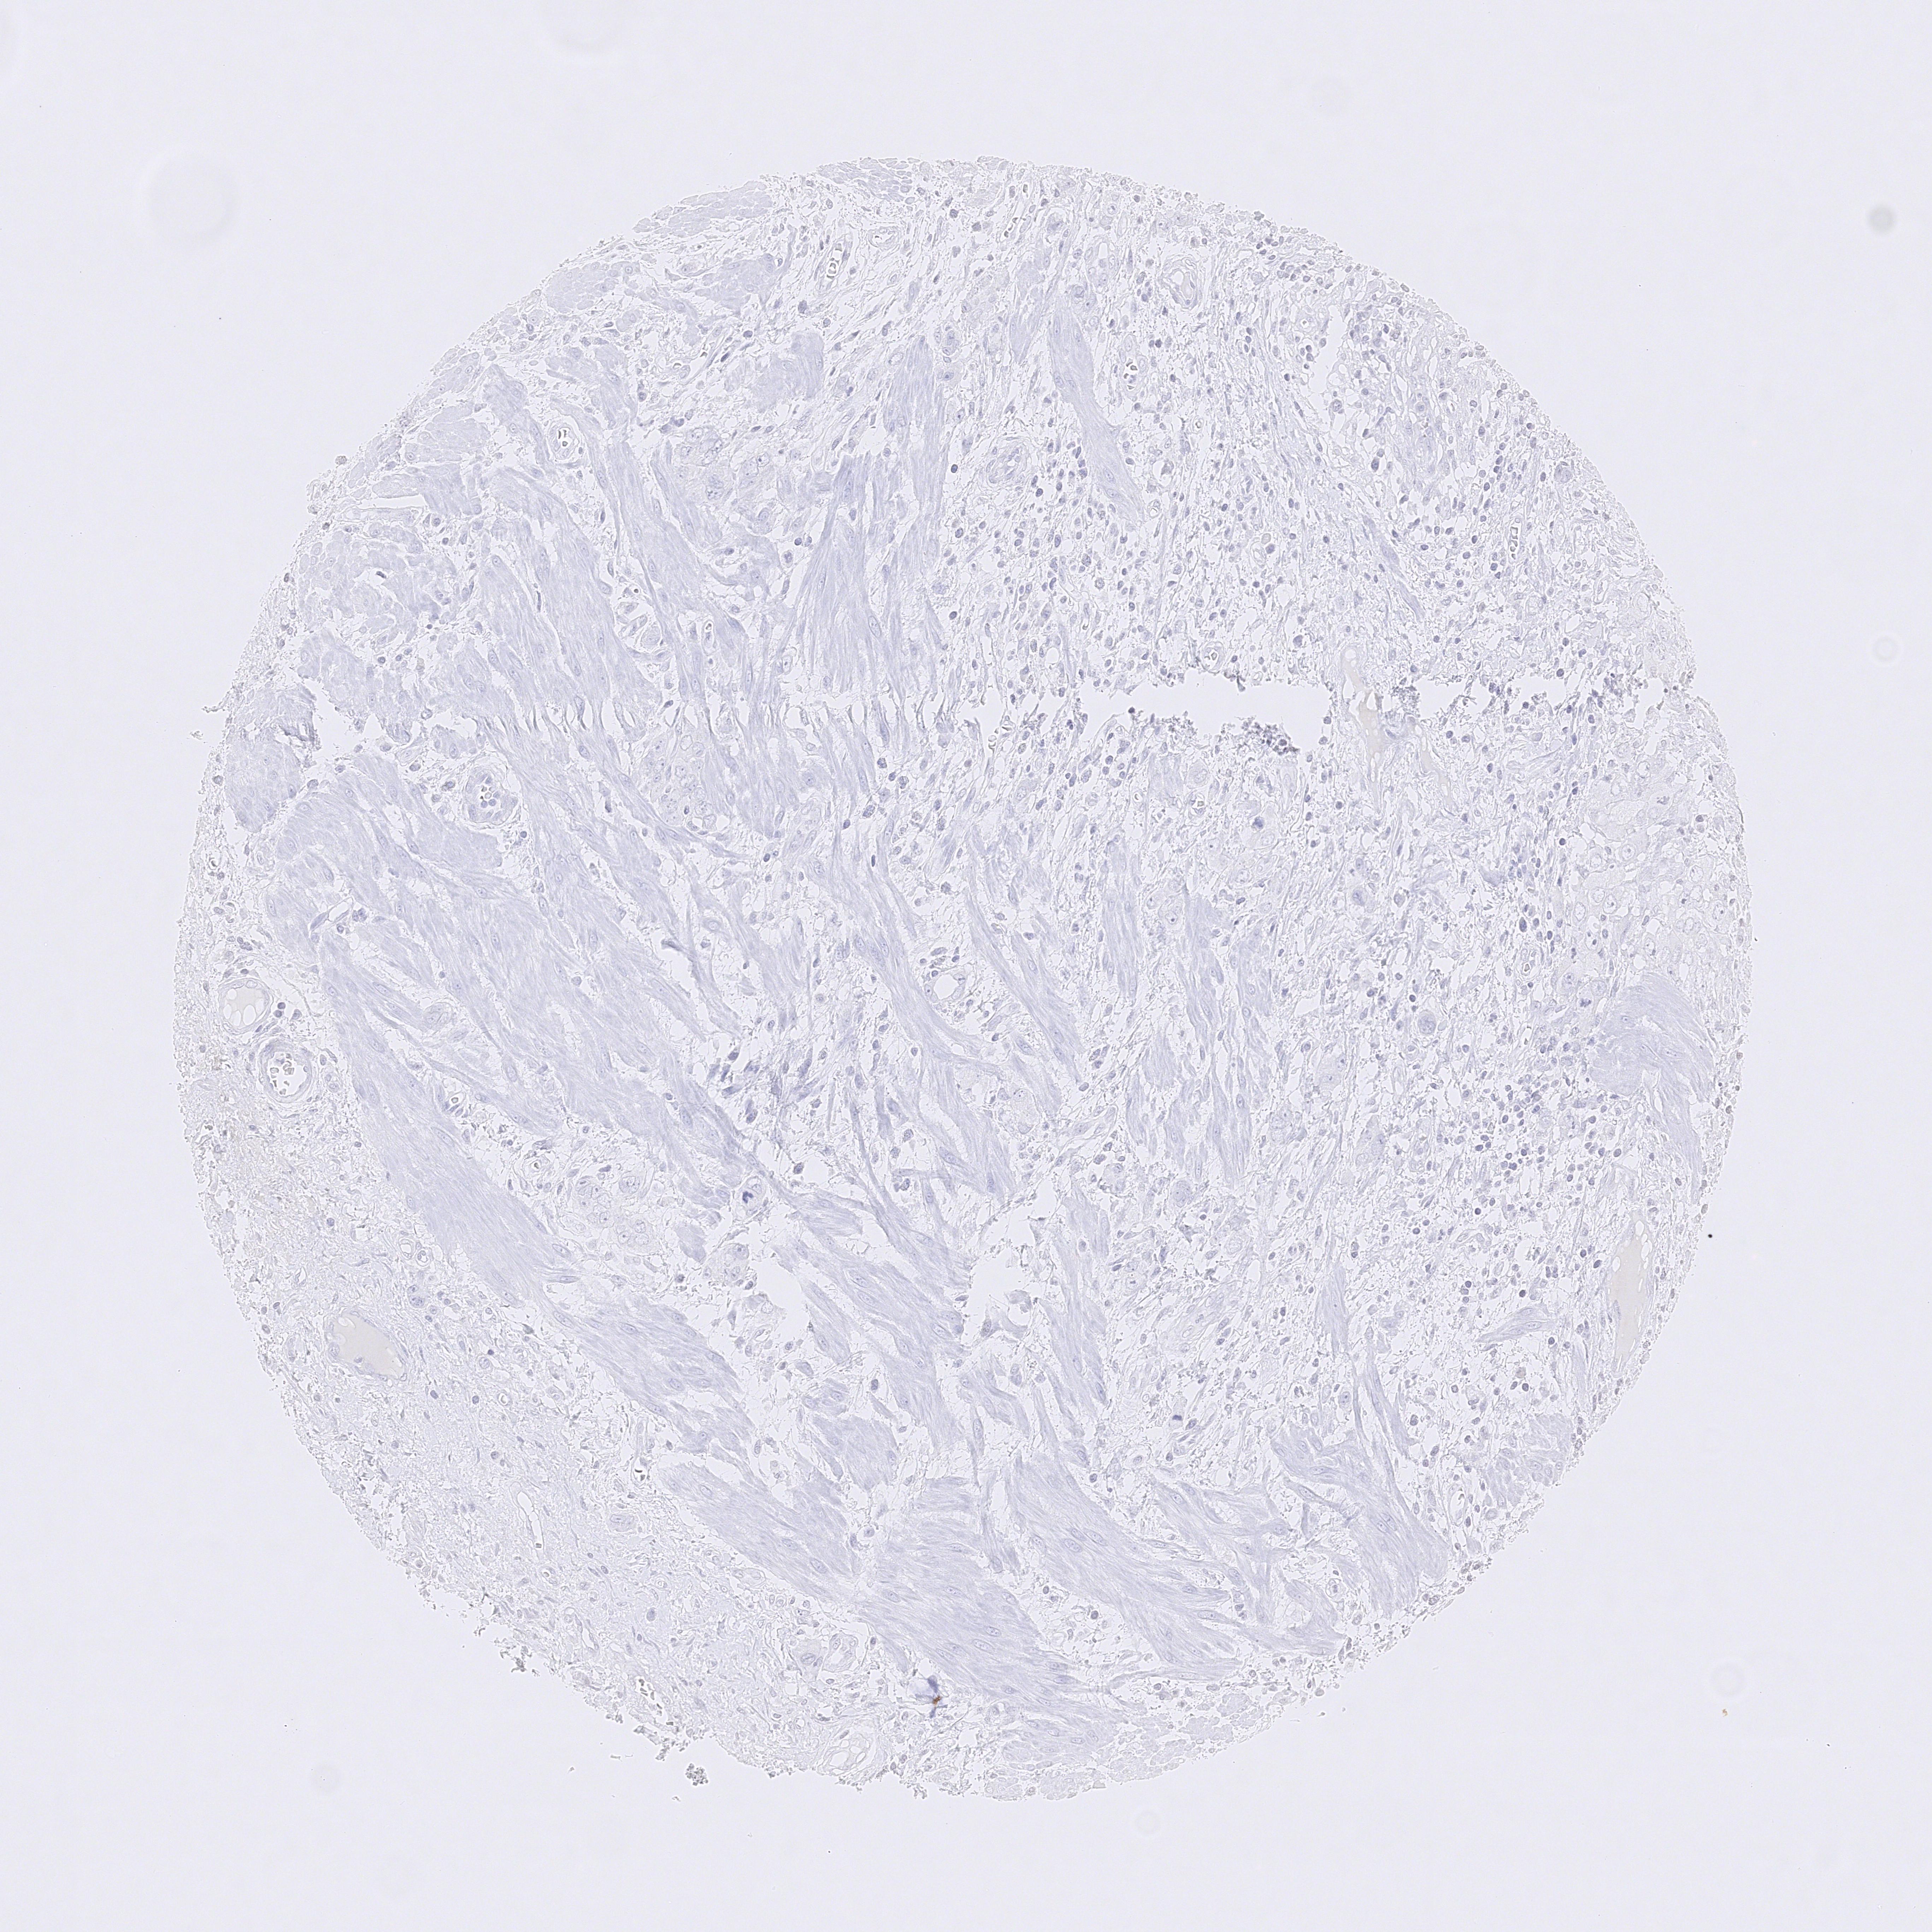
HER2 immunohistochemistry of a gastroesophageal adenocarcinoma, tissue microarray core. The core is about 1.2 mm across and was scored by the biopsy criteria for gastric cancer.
IHC score: 0
Interpretation: negative